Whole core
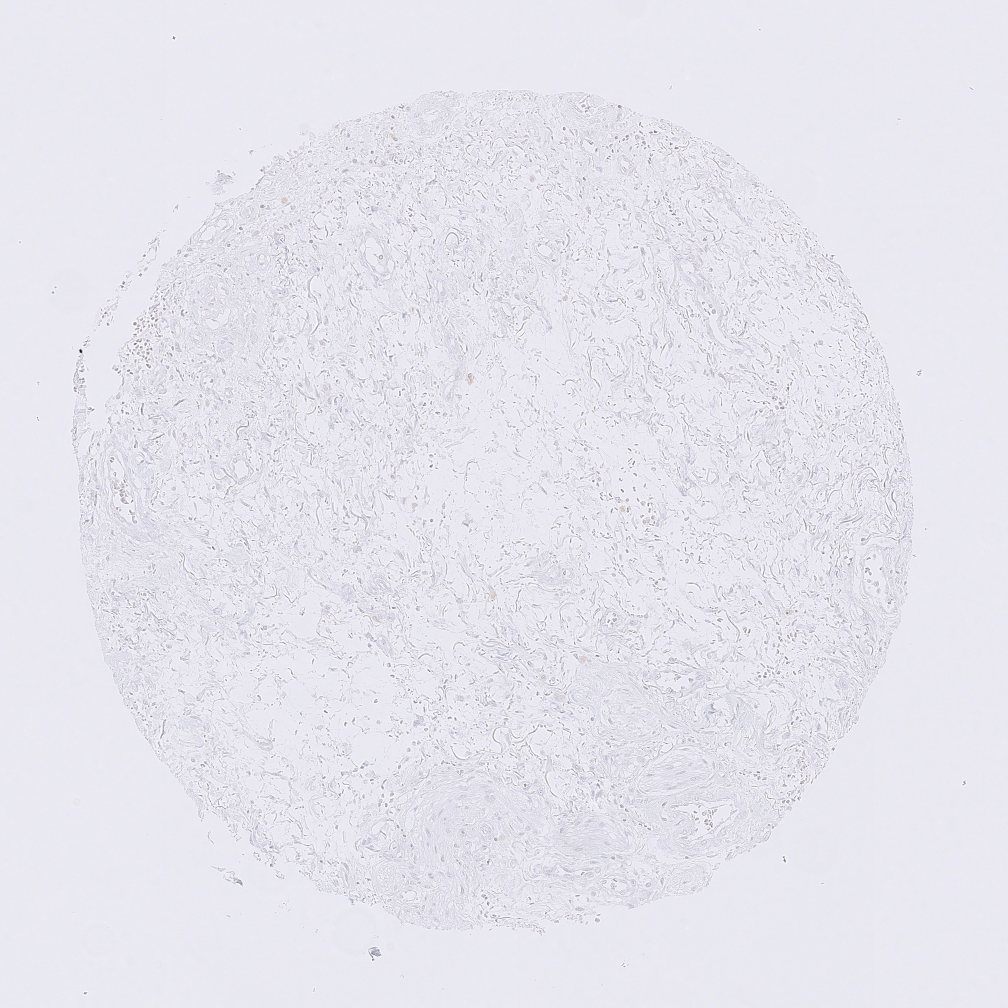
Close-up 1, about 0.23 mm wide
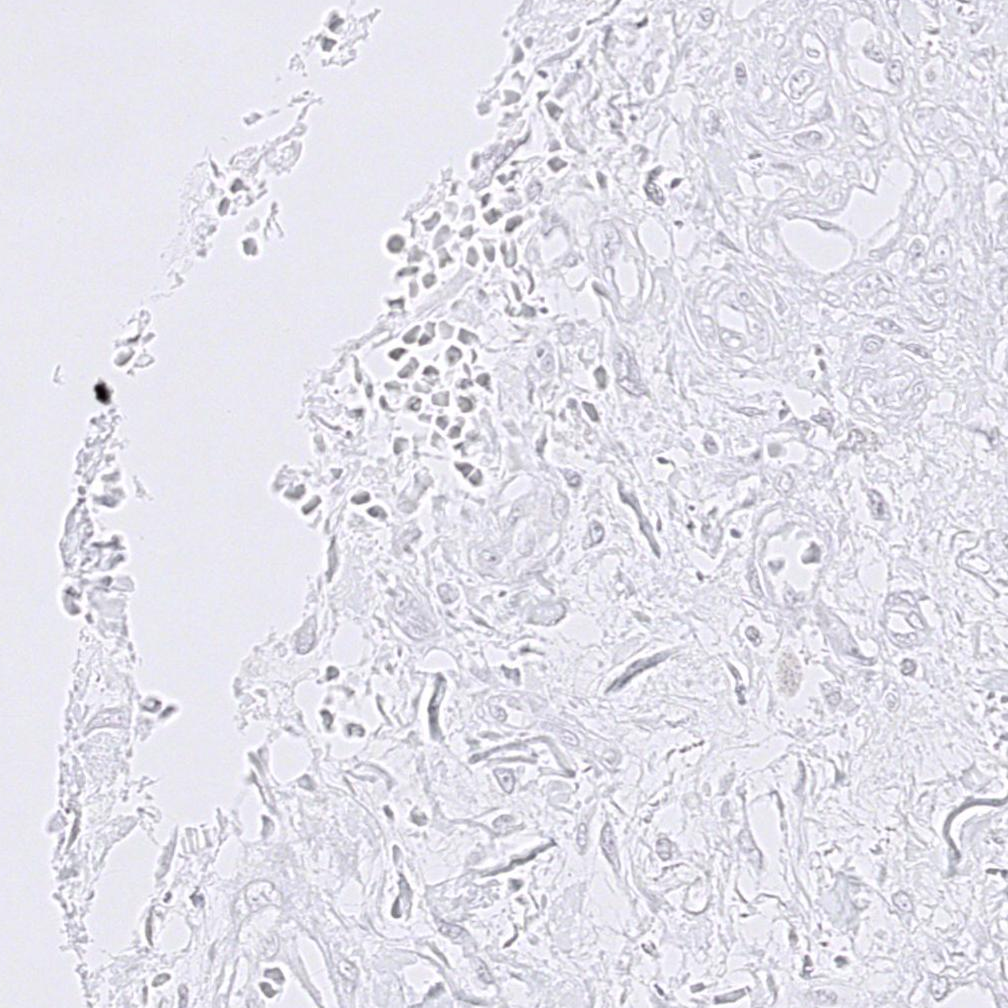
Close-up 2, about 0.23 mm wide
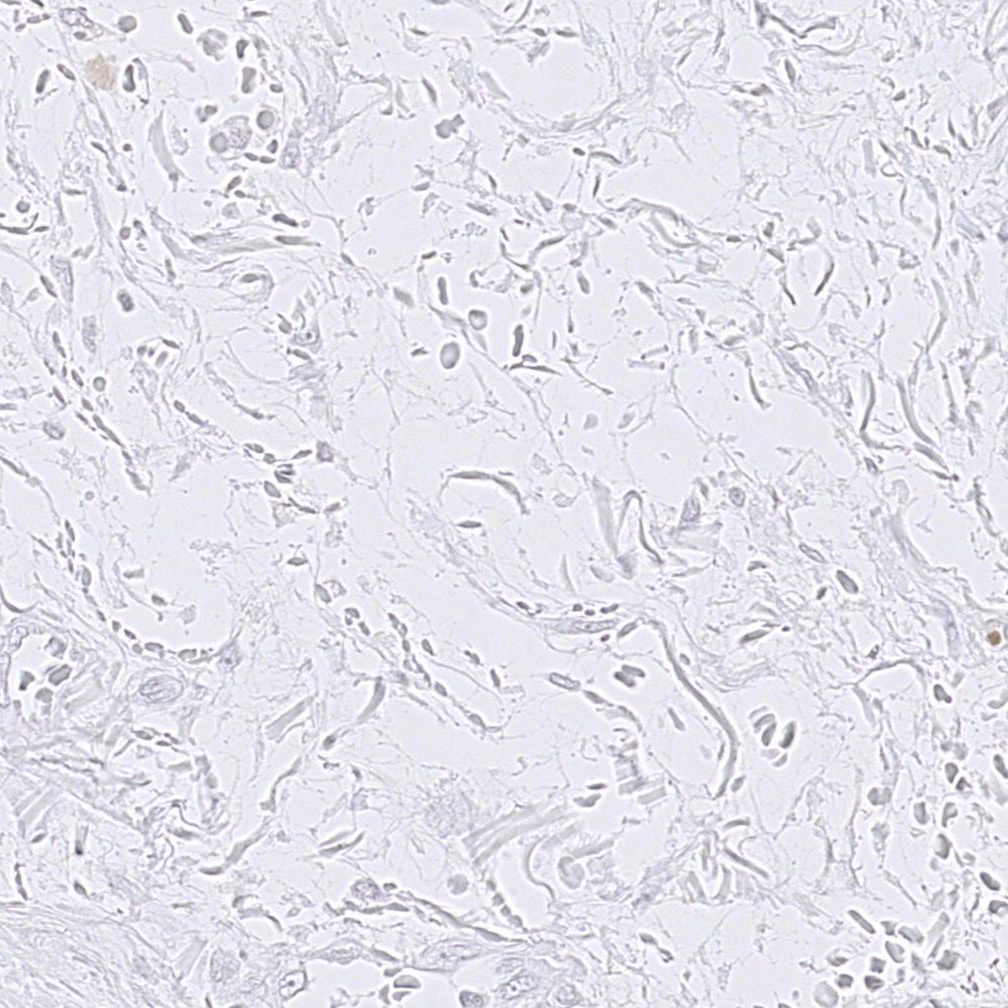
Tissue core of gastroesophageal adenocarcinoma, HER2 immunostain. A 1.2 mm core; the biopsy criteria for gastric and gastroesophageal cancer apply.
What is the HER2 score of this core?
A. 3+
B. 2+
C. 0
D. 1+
C. 0